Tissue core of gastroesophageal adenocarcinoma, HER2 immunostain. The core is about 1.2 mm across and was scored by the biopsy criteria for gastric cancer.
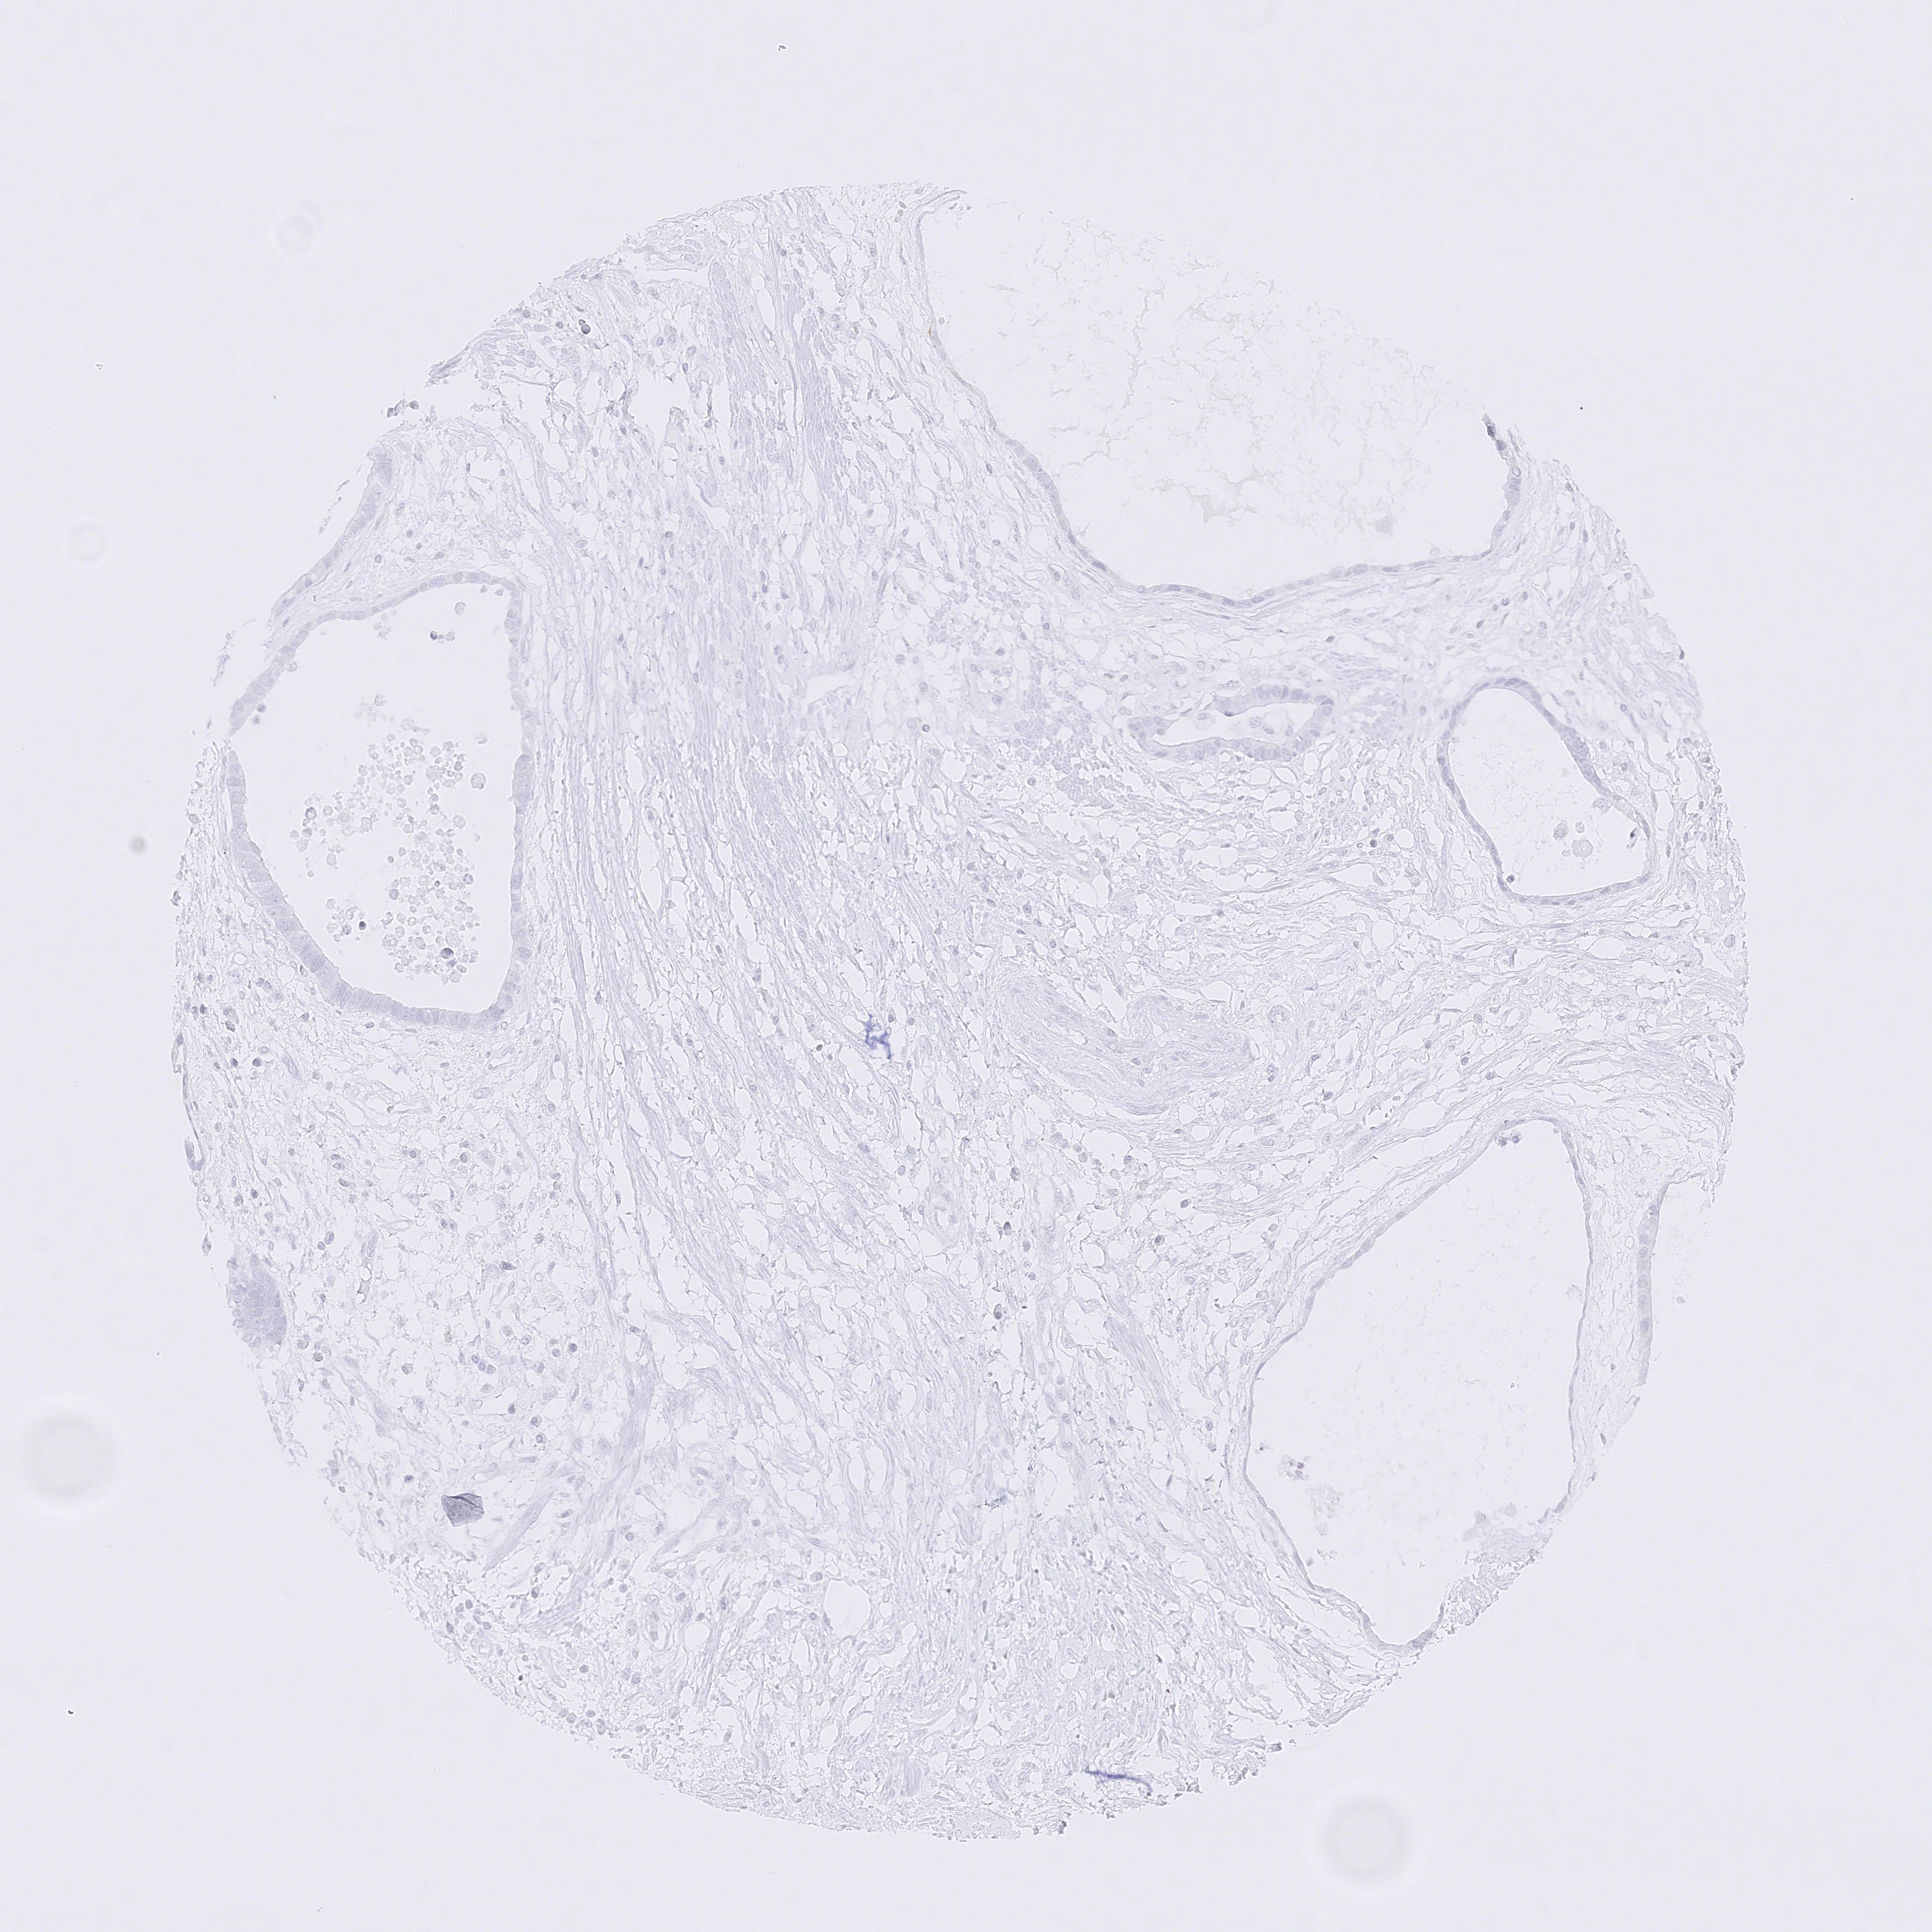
HER2 score: 0
Interpretation: negative